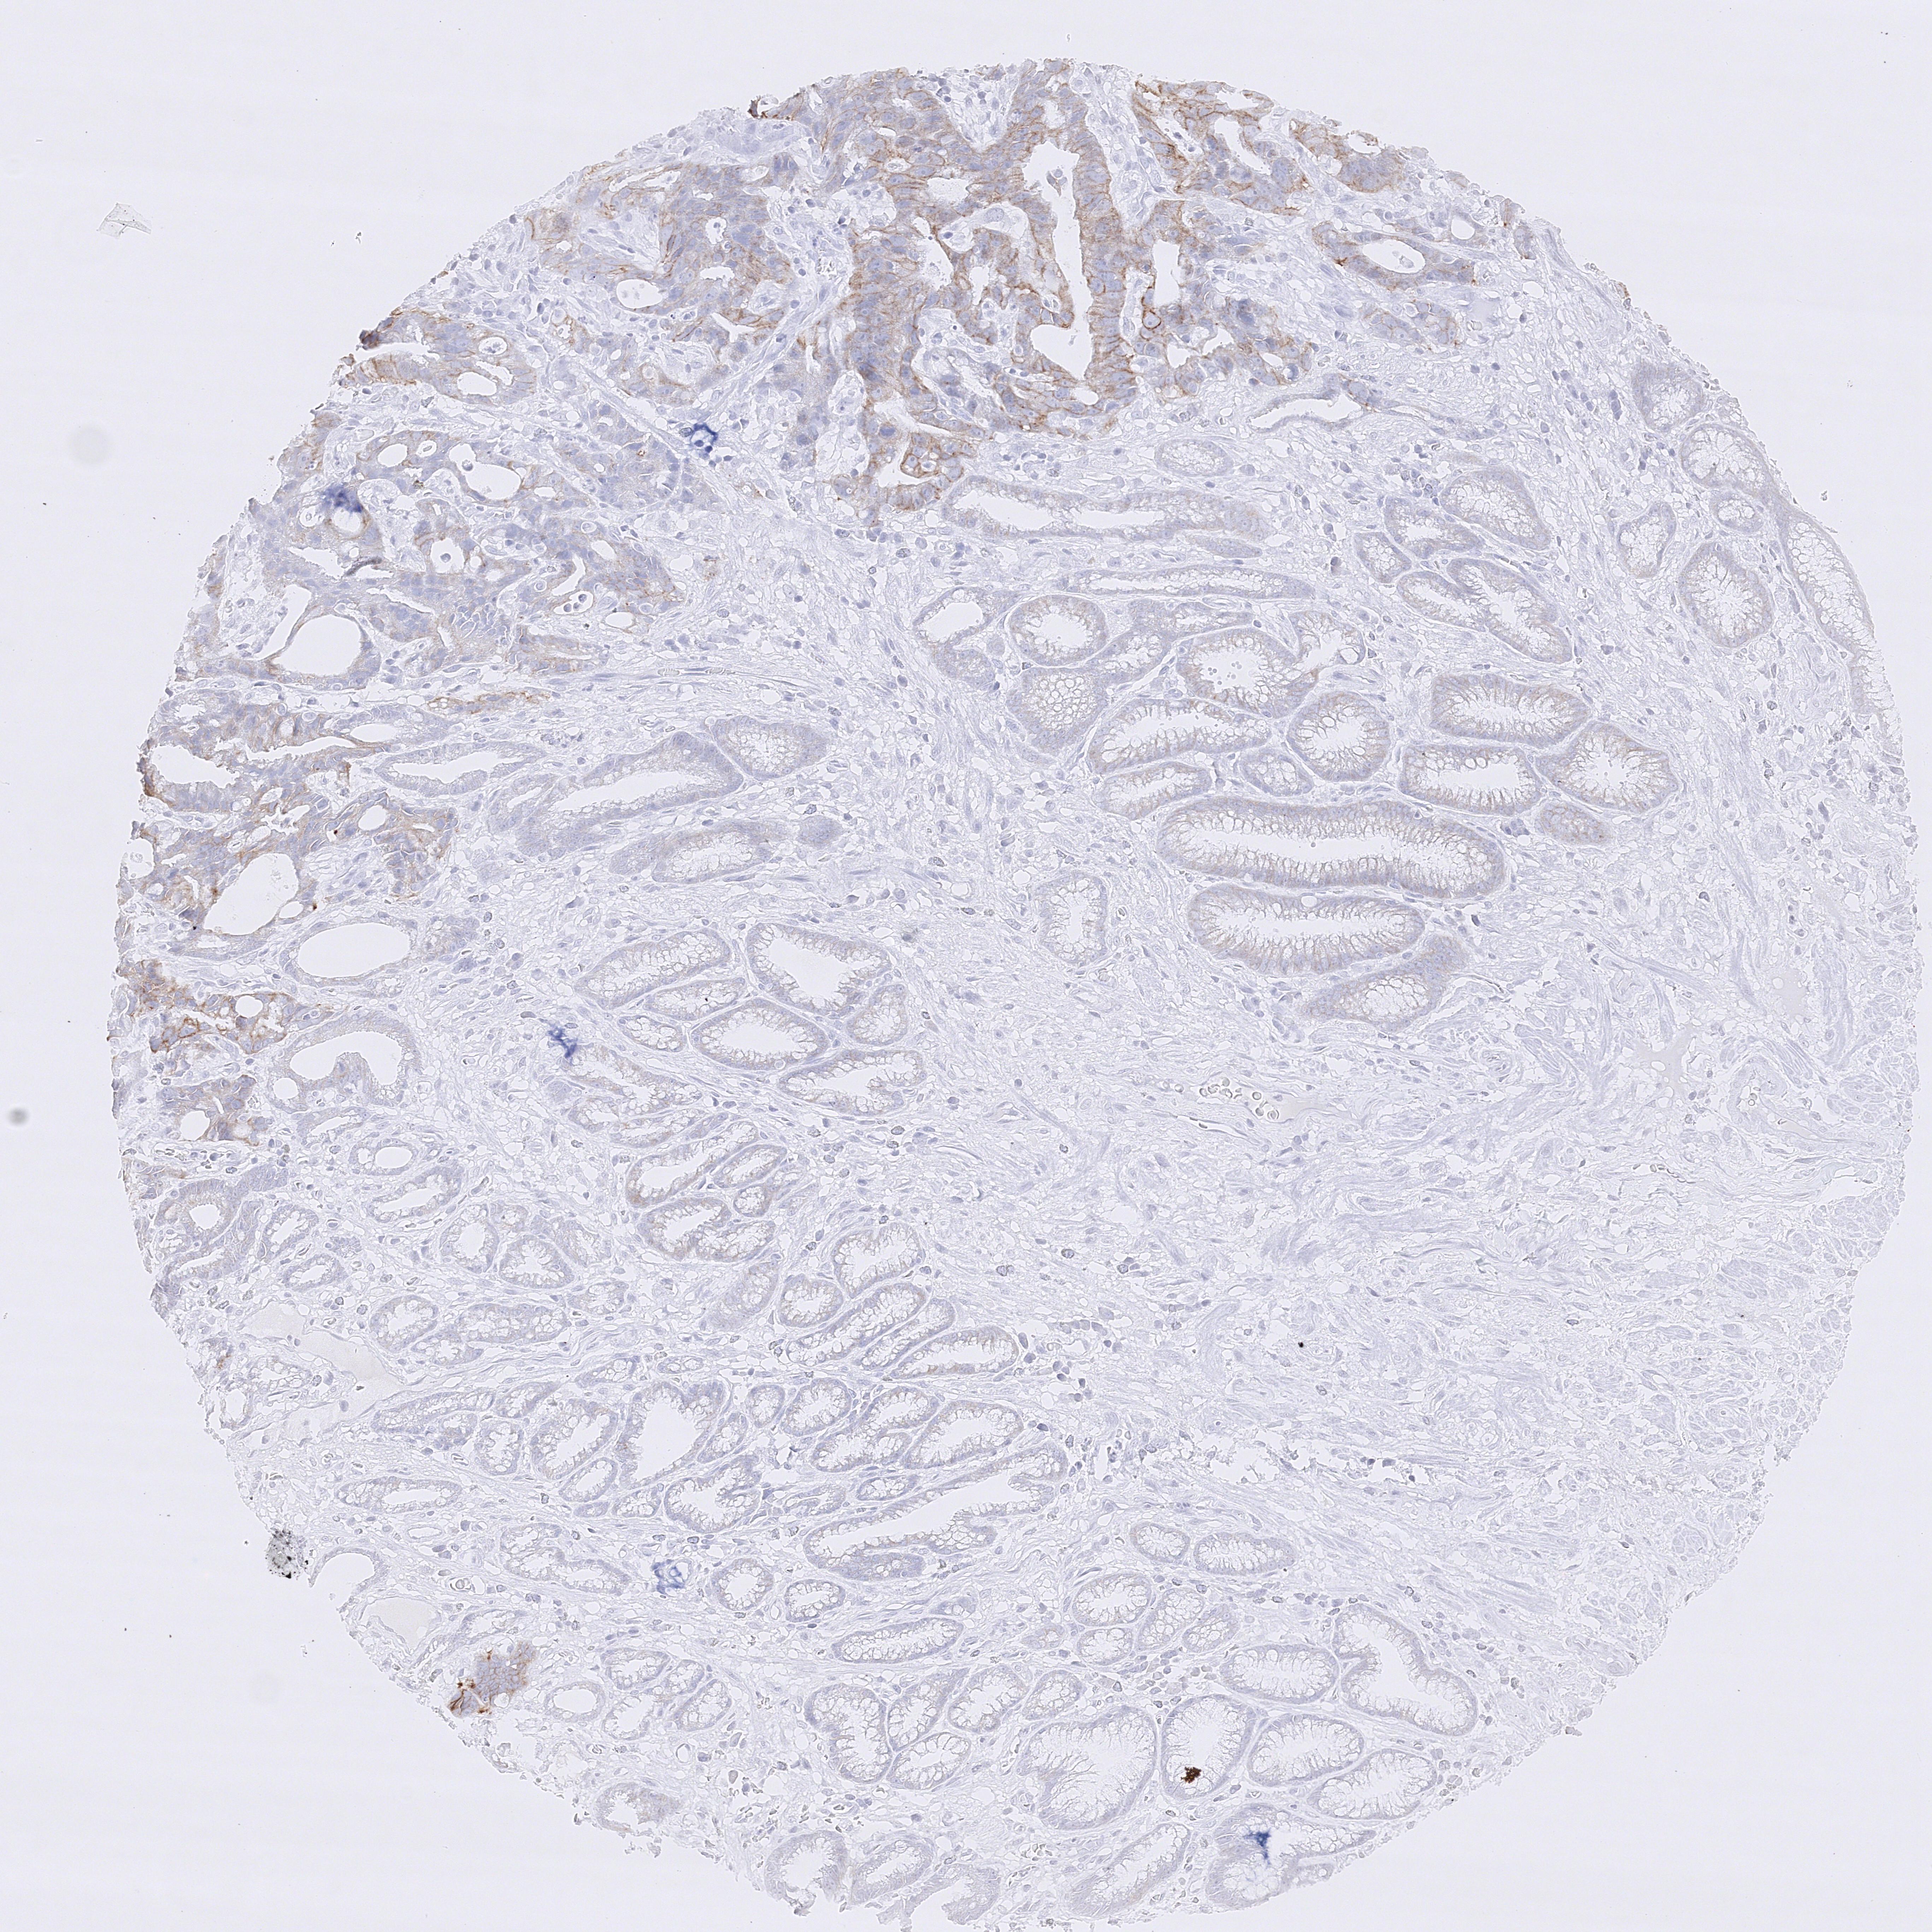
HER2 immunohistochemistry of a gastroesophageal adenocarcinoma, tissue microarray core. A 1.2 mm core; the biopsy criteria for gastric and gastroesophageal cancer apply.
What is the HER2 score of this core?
HER2 IHC score: 1+ (negative).